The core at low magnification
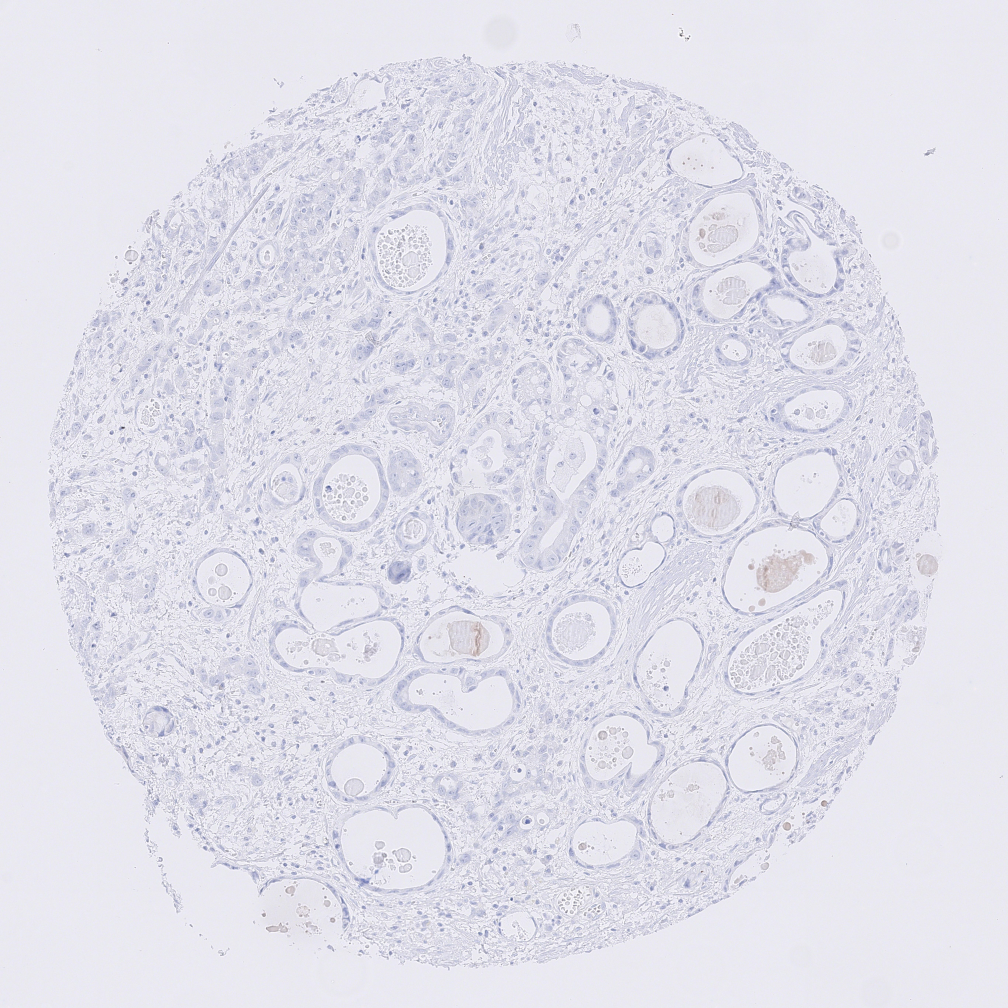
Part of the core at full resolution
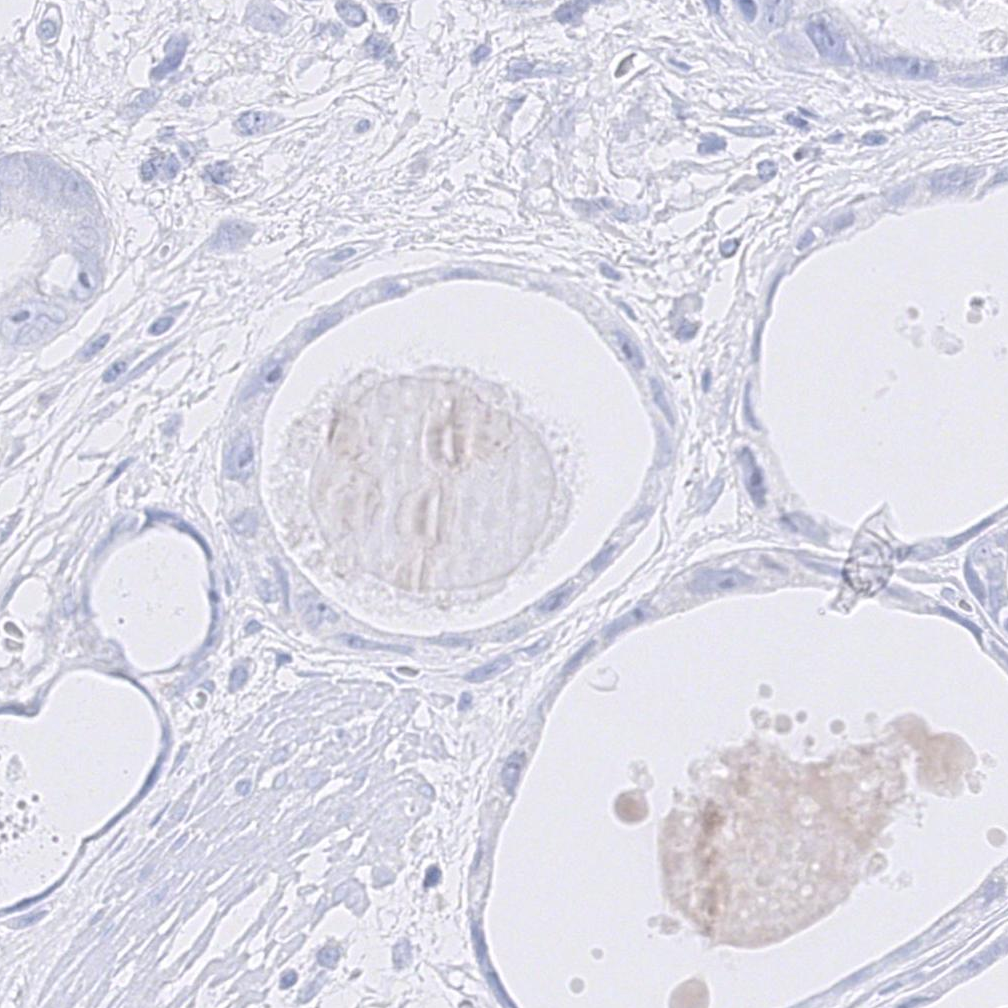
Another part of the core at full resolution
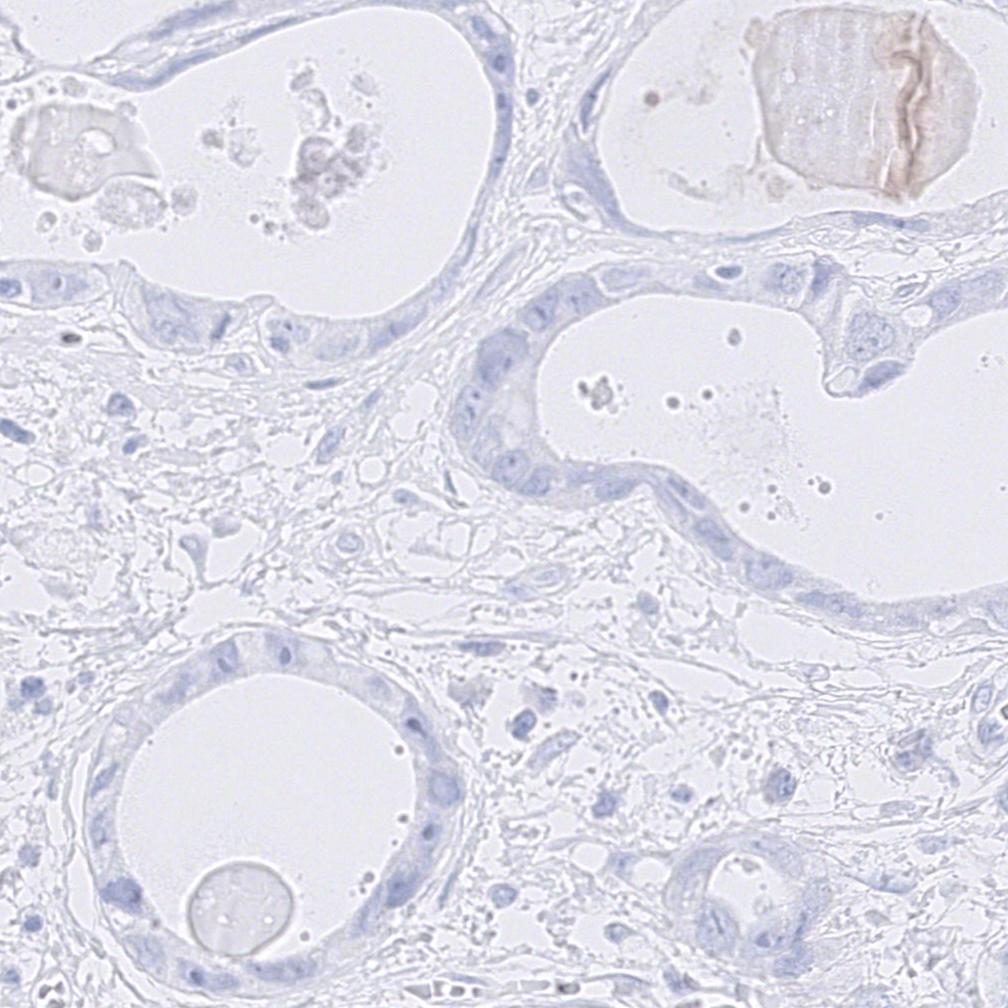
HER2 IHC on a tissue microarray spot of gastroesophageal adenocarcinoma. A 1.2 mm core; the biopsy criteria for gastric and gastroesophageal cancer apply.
HER2 score: 0
Interpretation: negative